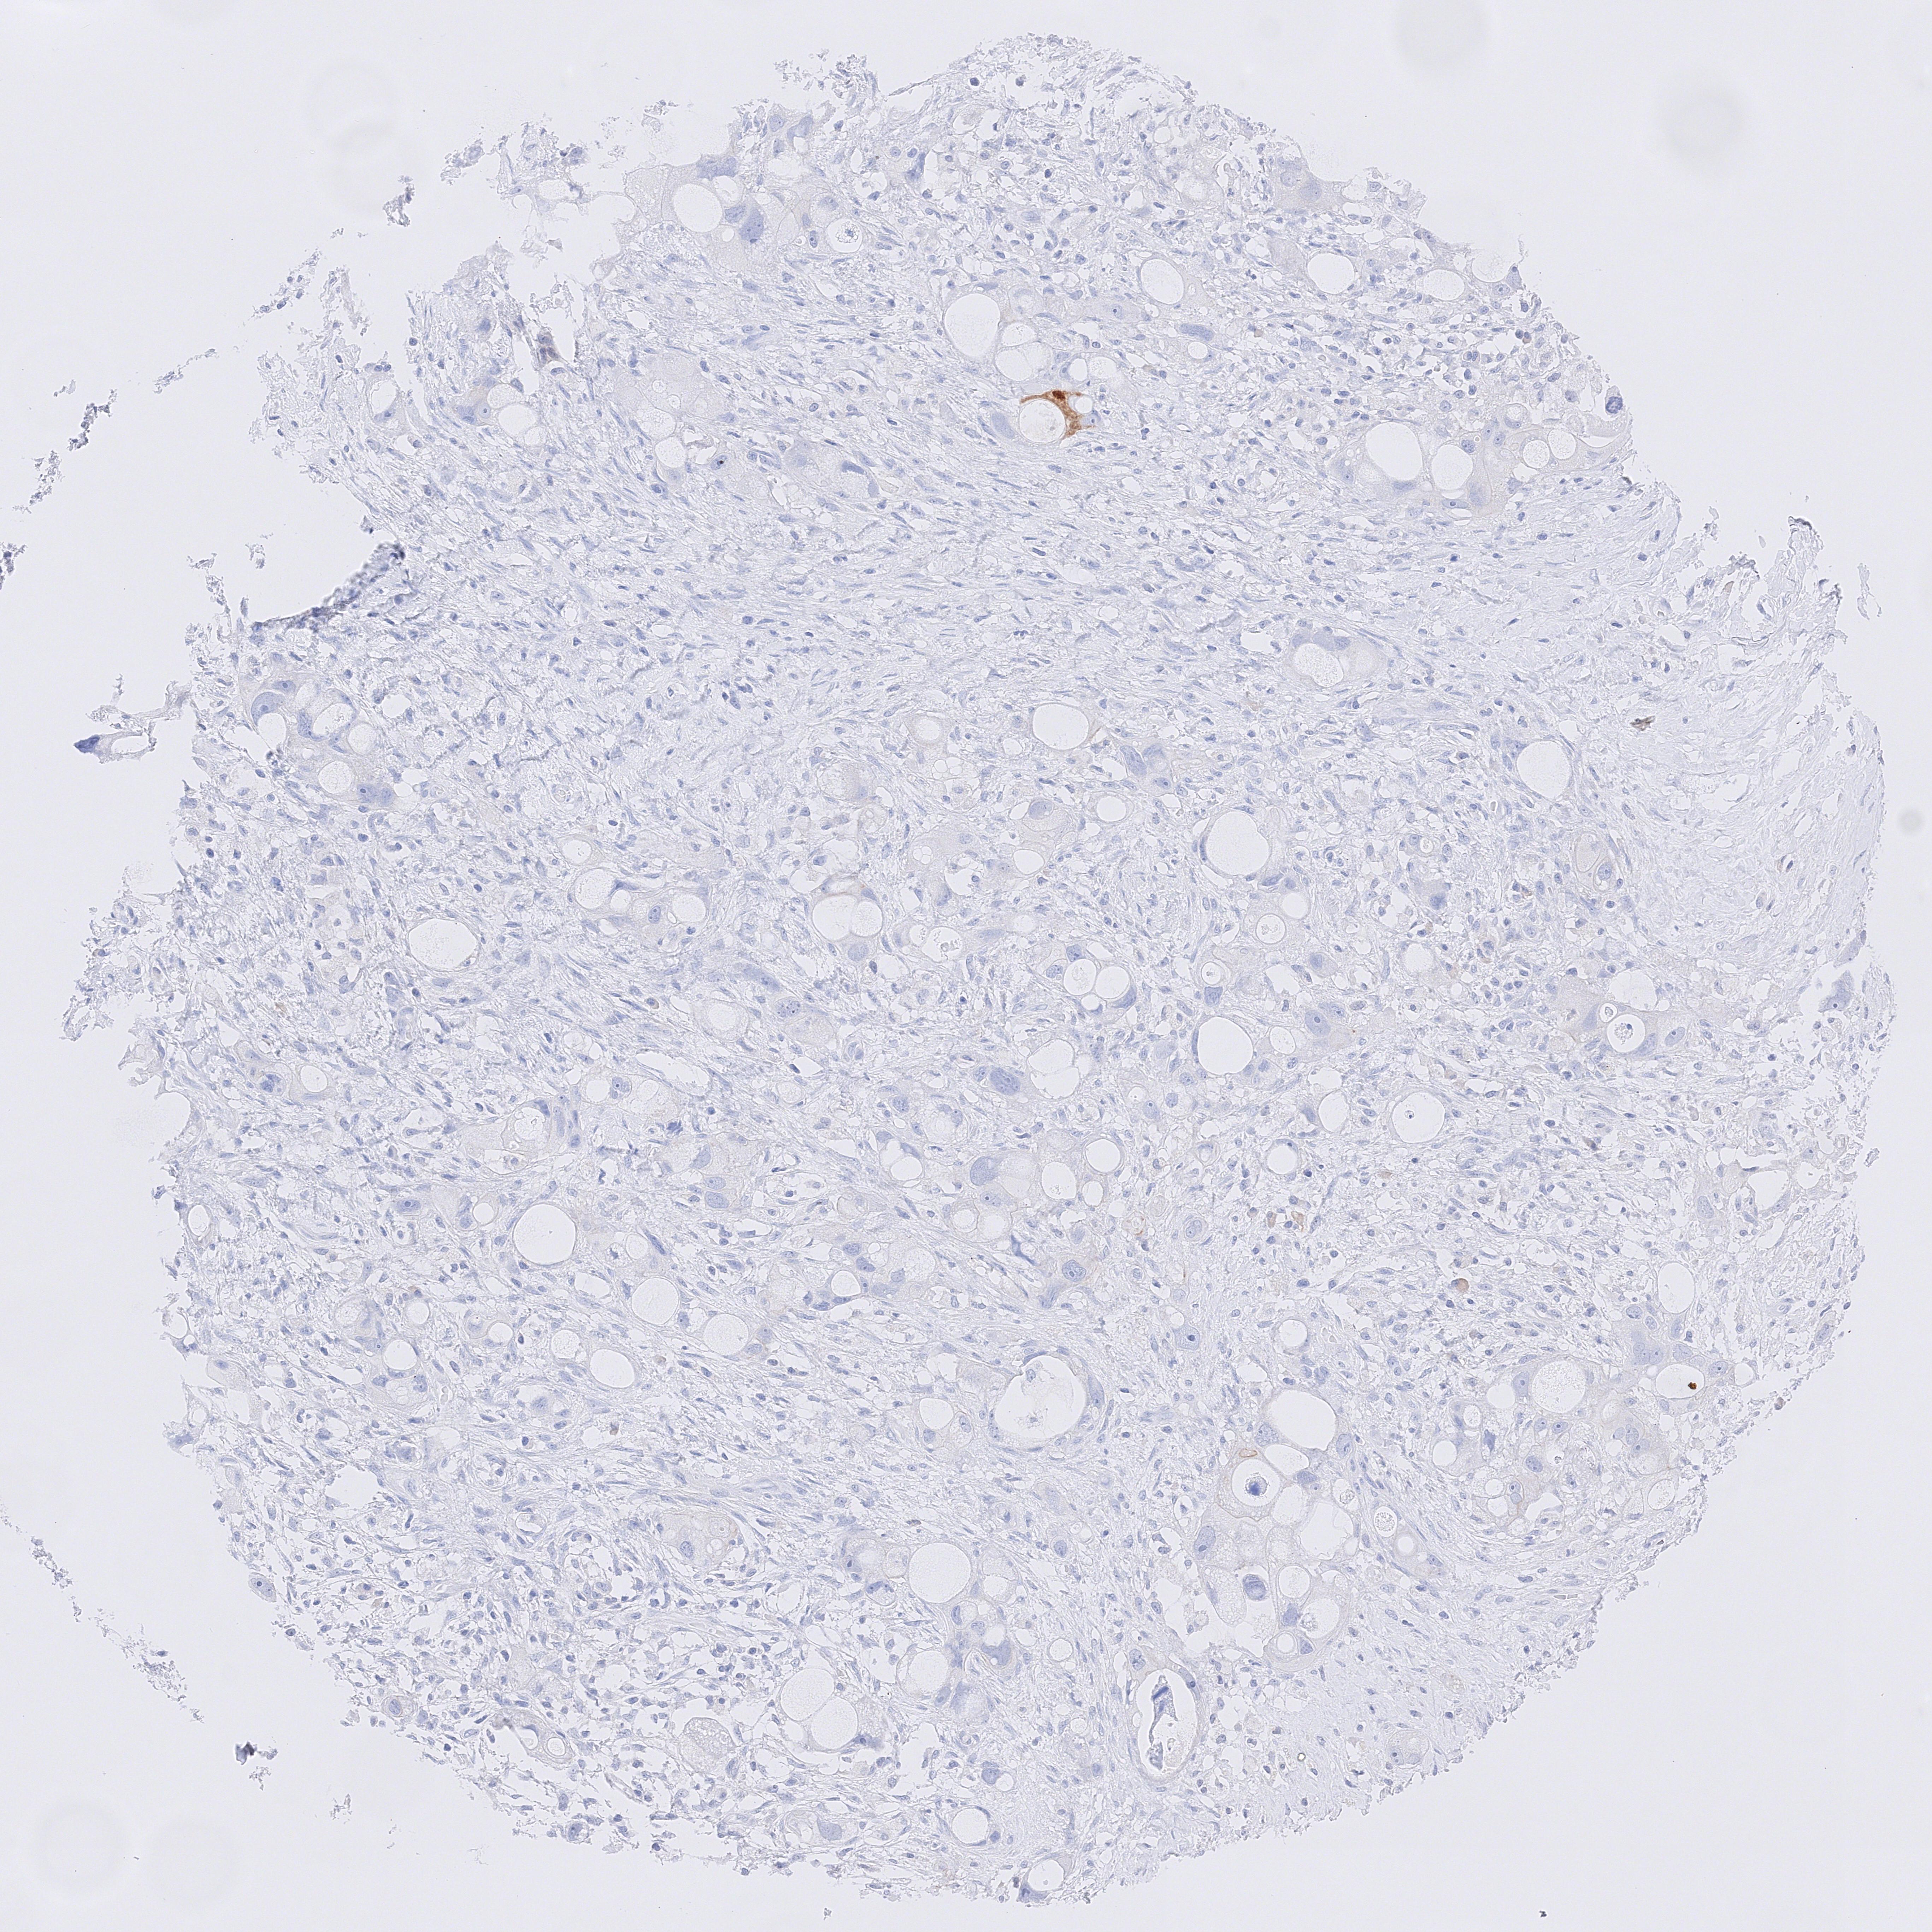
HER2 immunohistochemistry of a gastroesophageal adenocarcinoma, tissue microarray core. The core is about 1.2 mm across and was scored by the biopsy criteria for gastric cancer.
The core is HER2-negative.